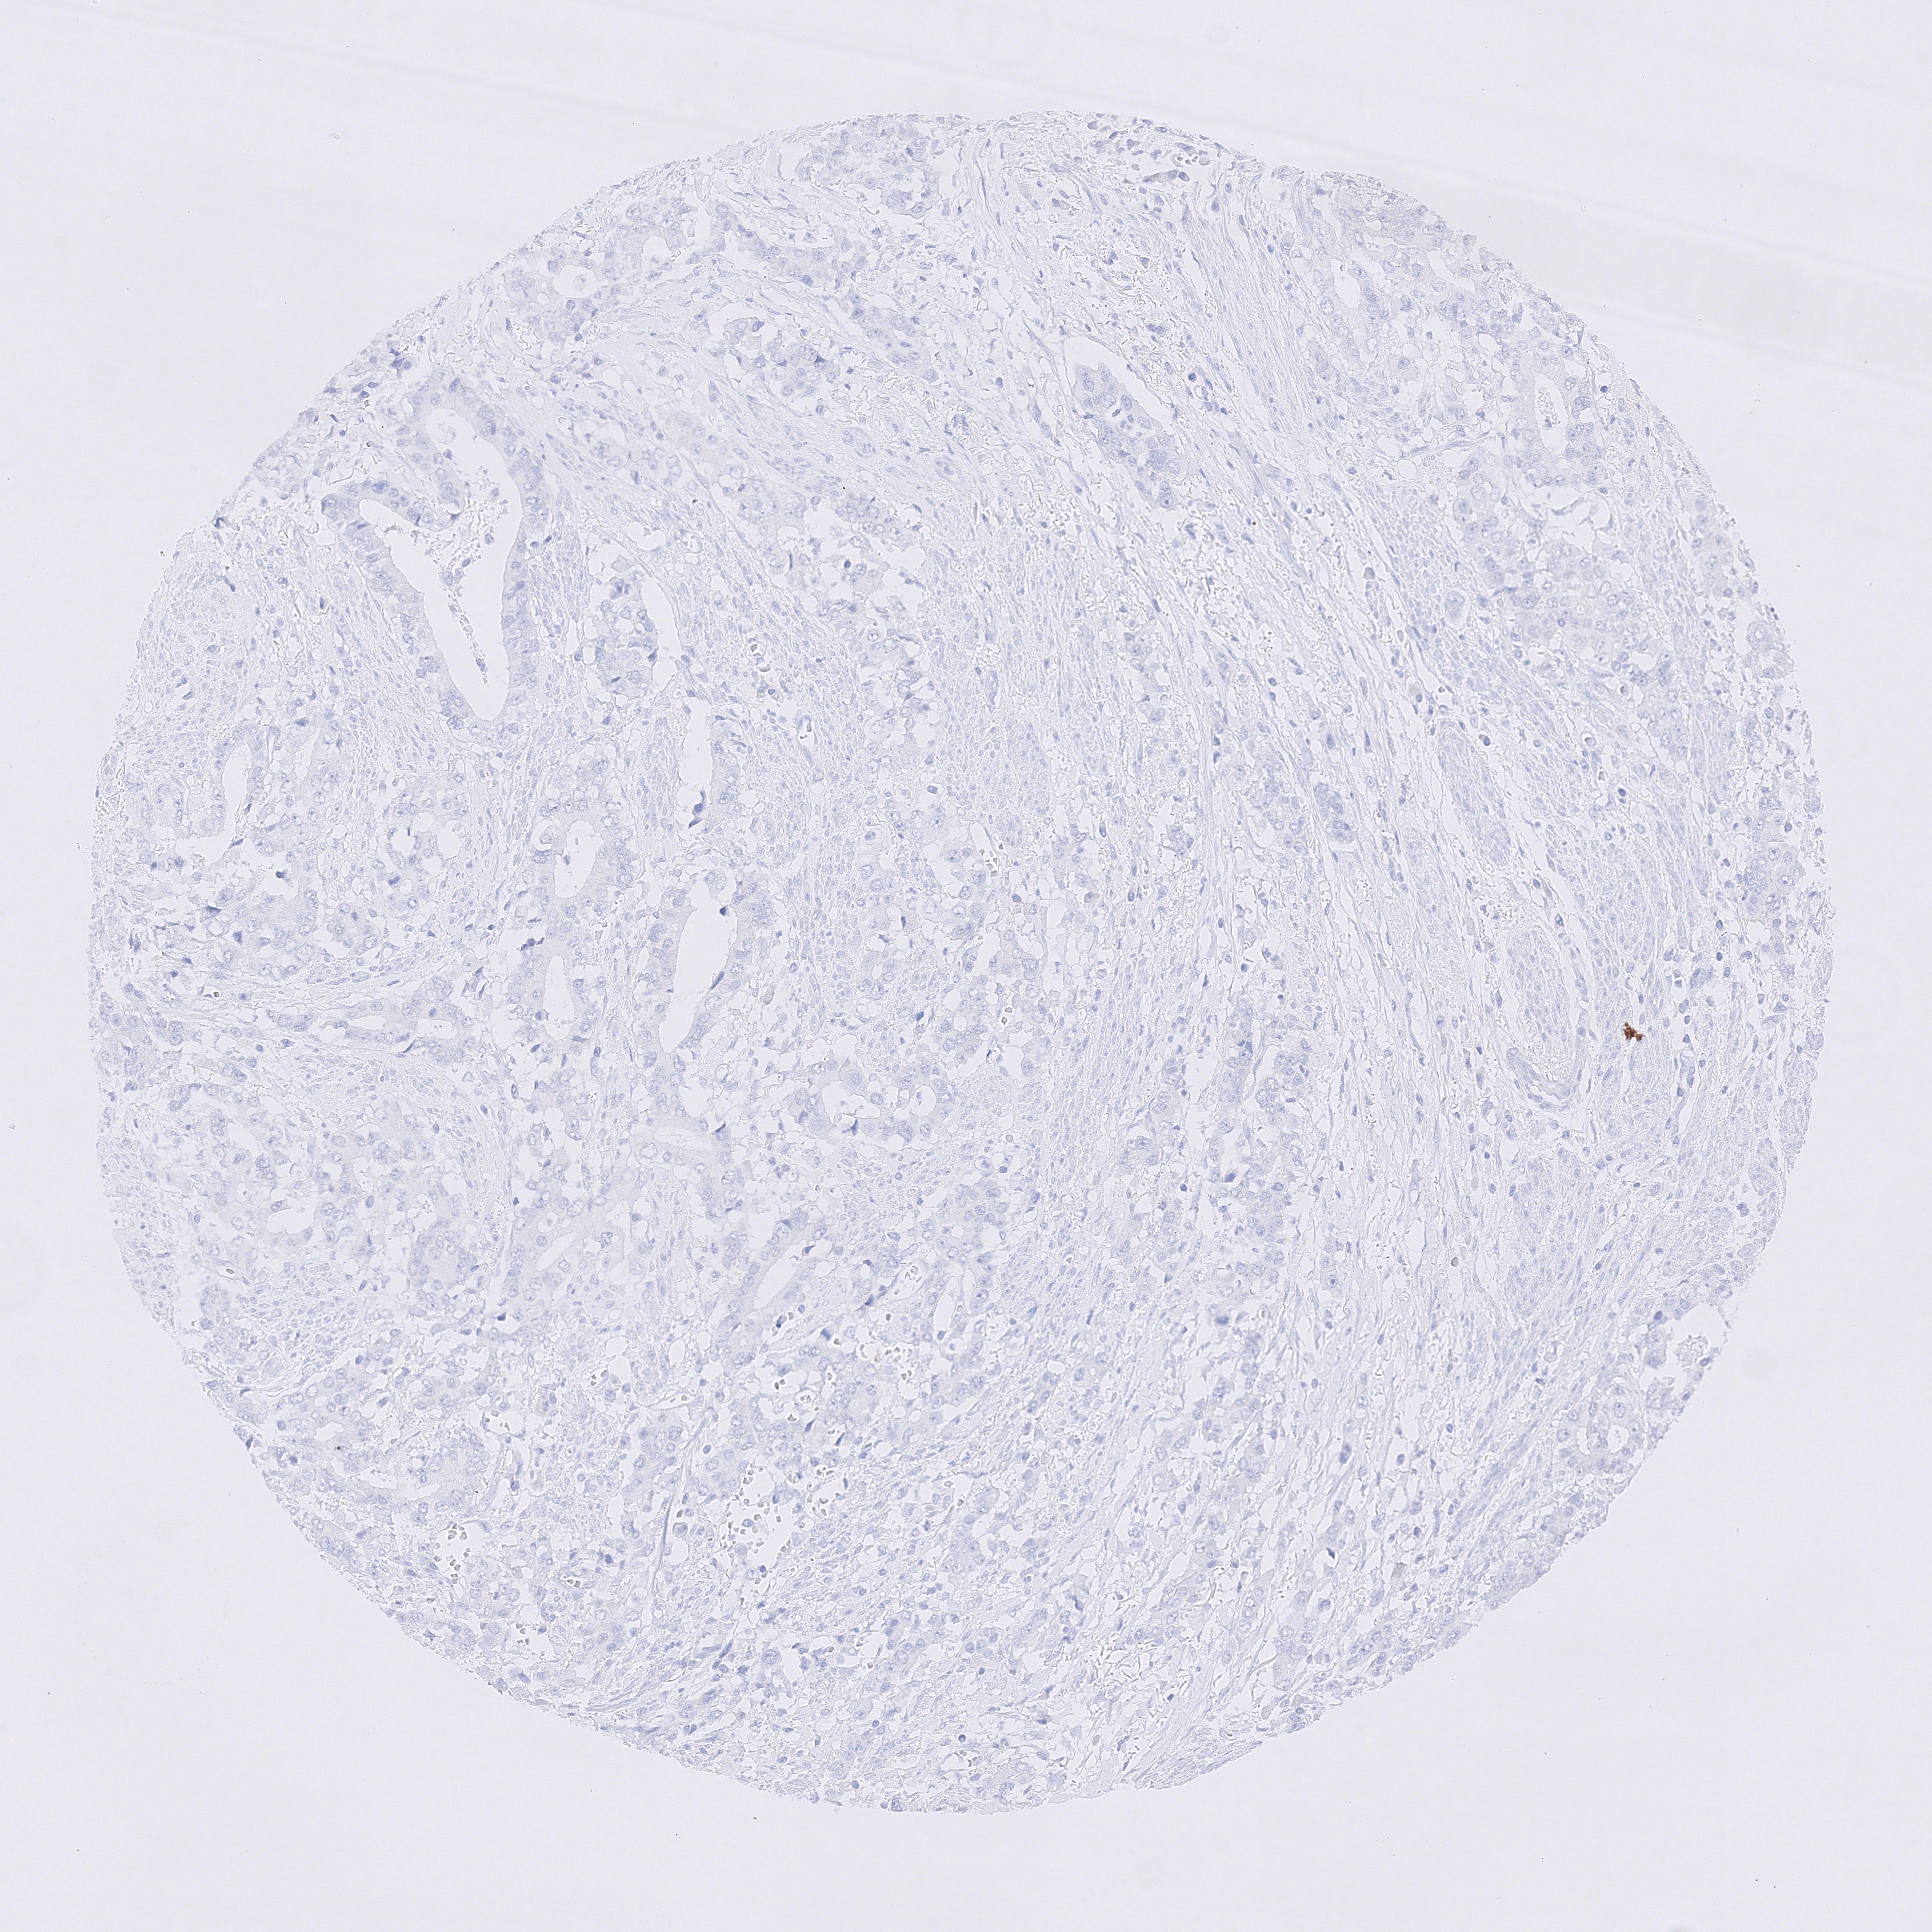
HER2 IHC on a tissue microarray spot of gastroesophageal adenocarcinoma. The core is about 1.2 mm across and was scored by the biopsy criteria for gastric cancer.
IHC score: 0
Interpretation: negative